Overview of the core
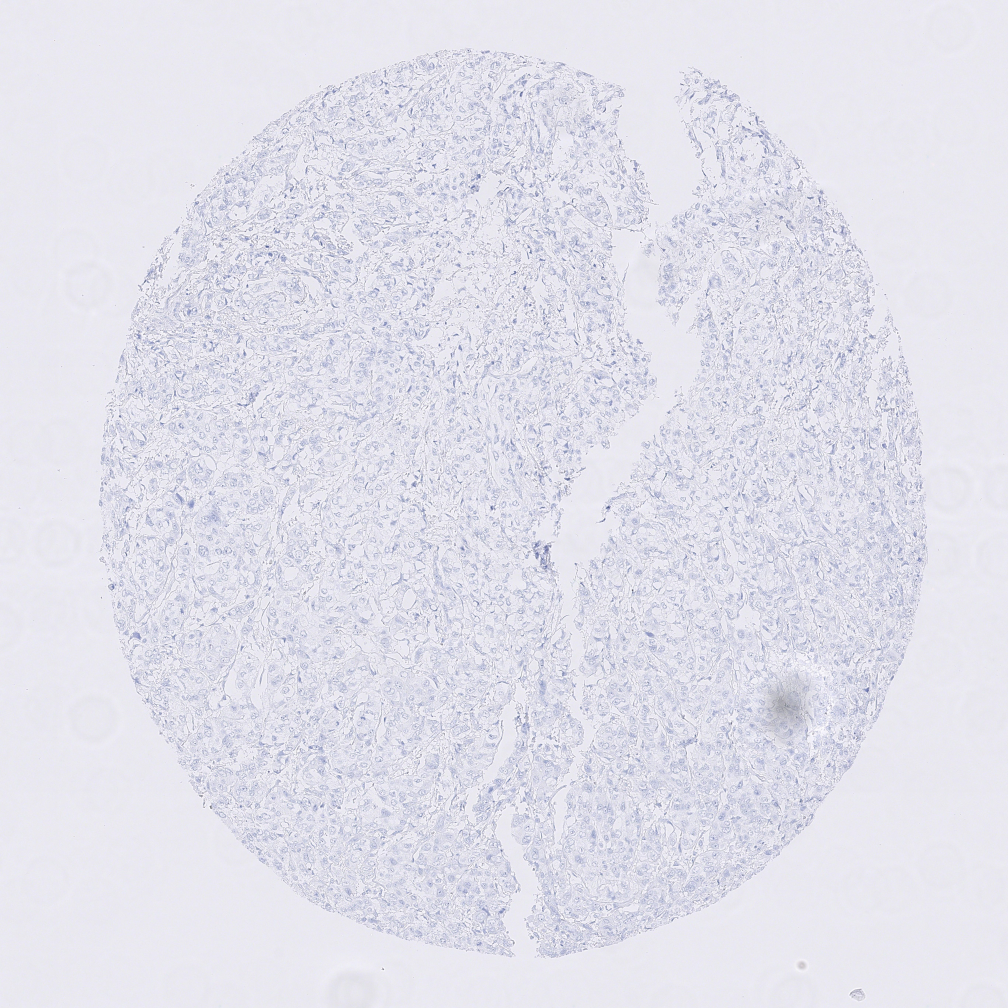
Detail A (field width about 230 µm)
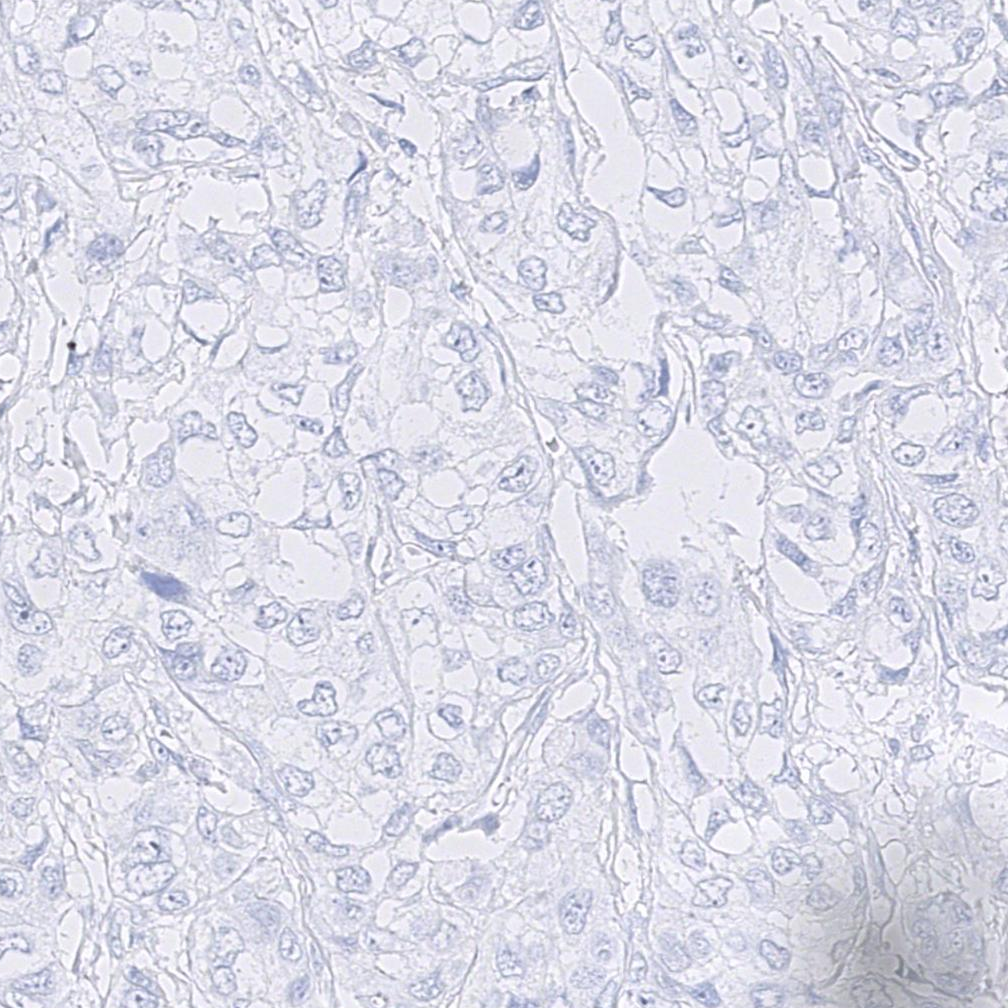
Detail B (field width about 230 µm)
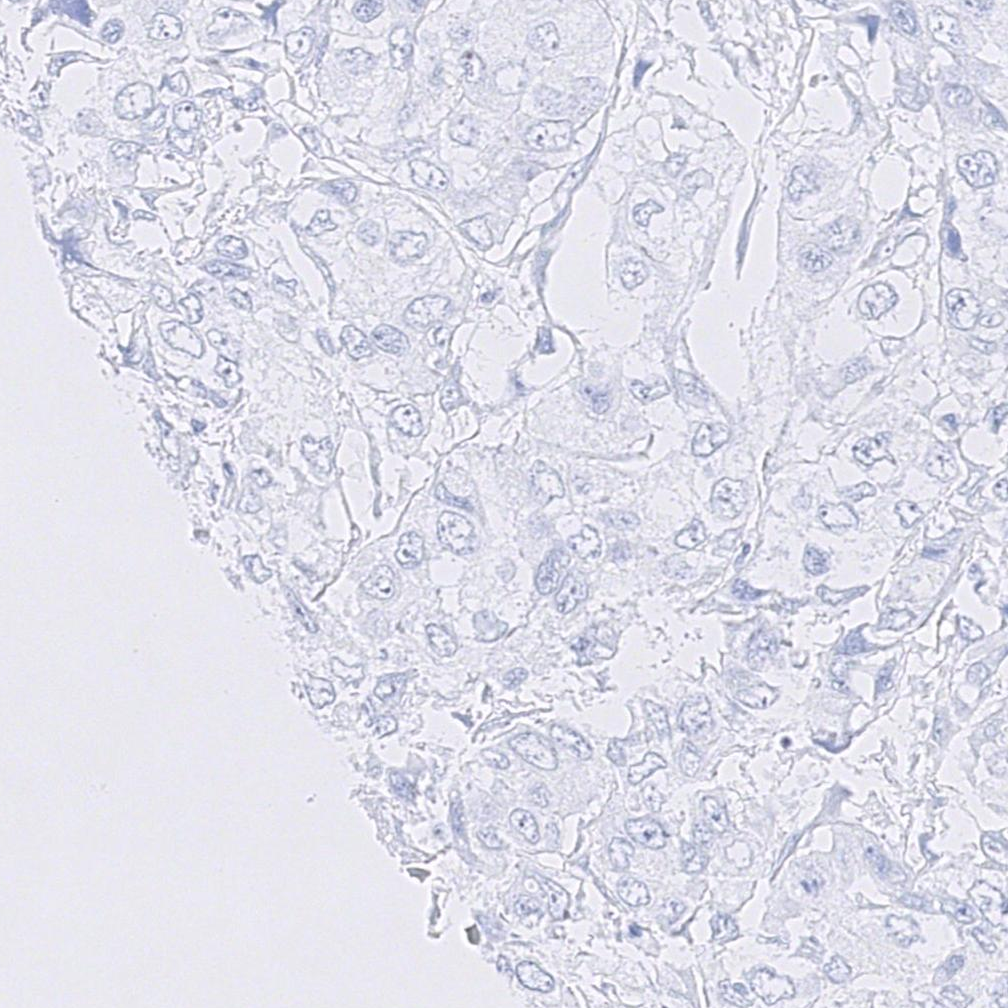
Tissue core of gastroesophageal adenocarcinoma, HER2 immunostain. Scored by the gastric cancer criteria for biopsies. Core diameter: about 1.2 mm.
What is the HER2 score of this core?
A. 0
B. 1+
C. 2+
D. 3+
A. 0